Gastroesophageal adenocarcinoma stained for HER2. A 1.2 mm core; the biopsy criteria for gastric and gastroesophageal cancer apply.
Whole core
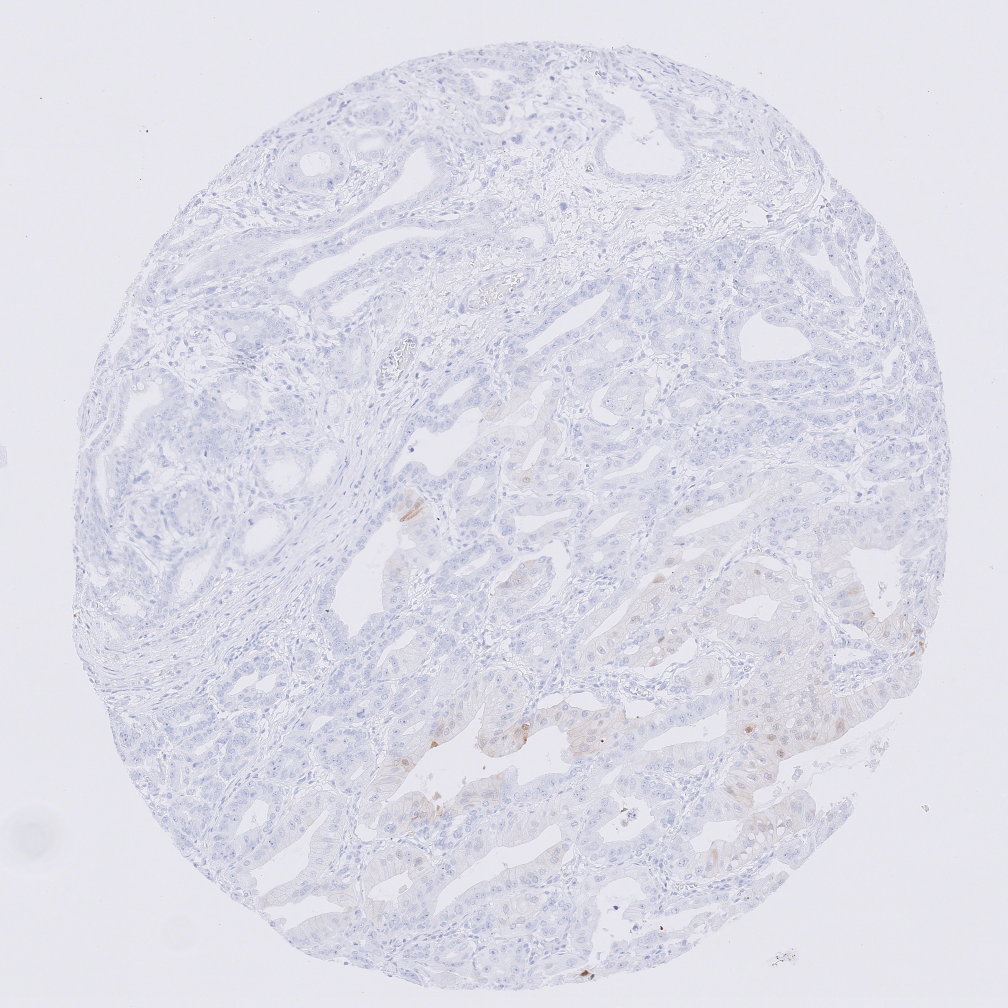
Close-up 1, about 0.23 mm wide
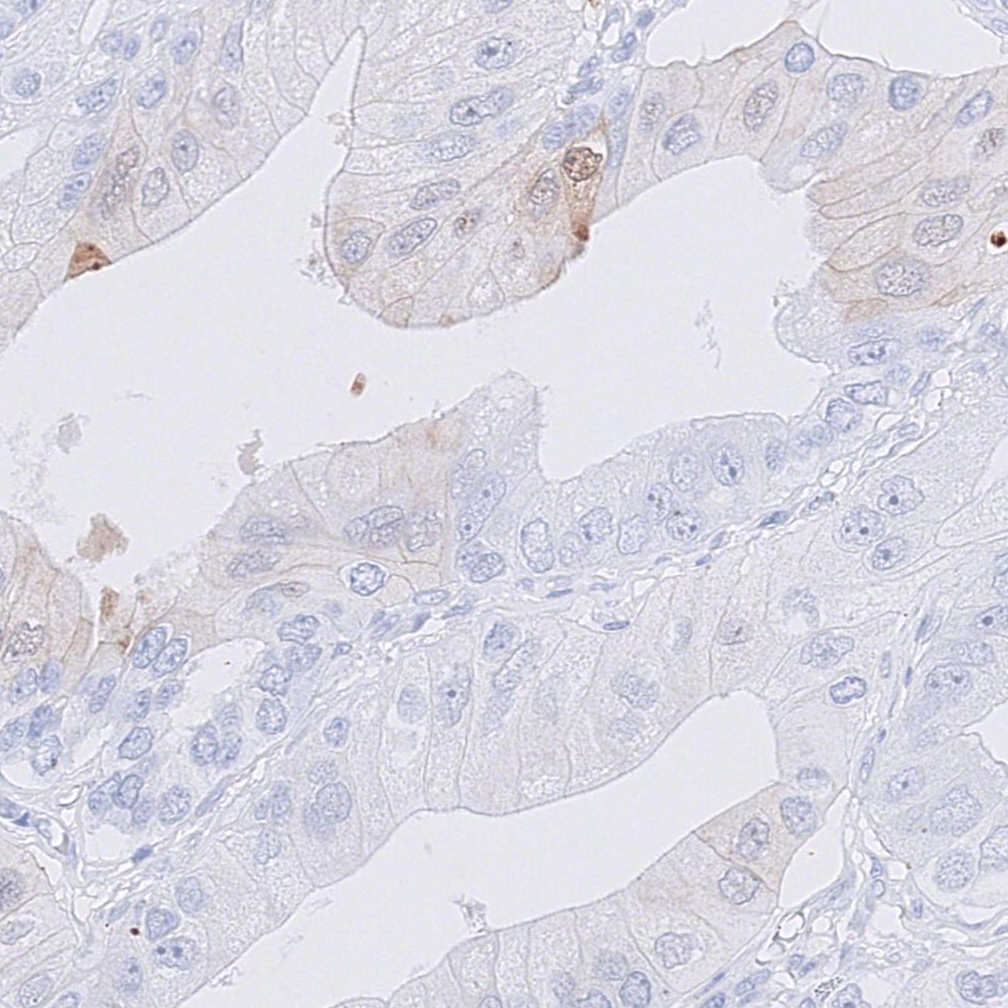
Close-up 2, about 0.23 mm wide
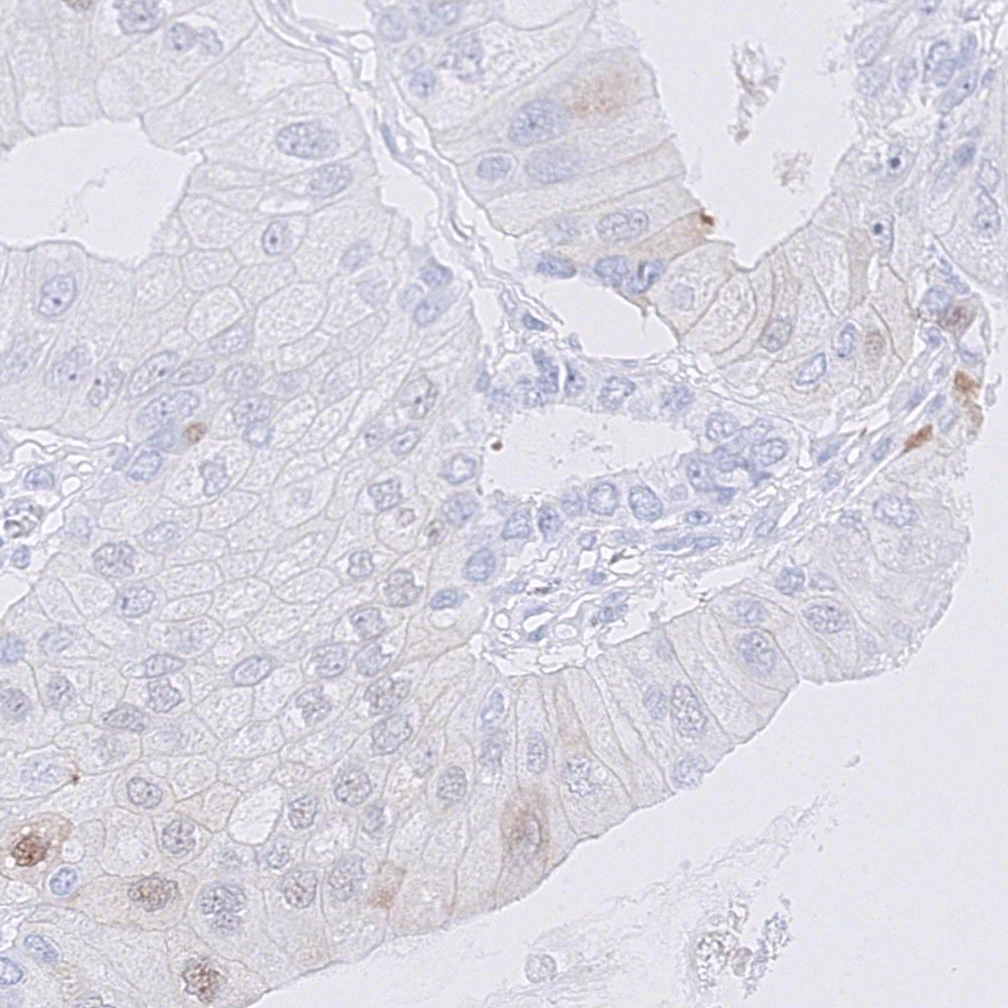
Score 1+, which is negative.